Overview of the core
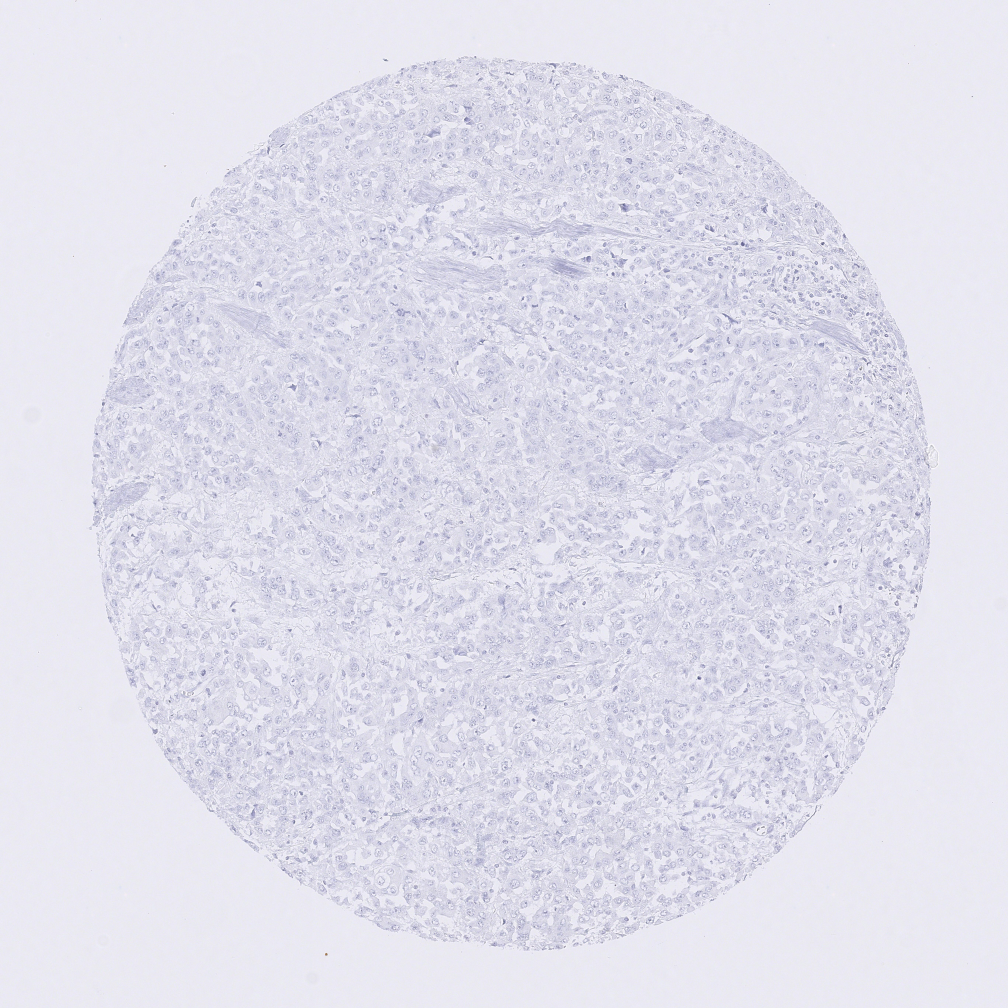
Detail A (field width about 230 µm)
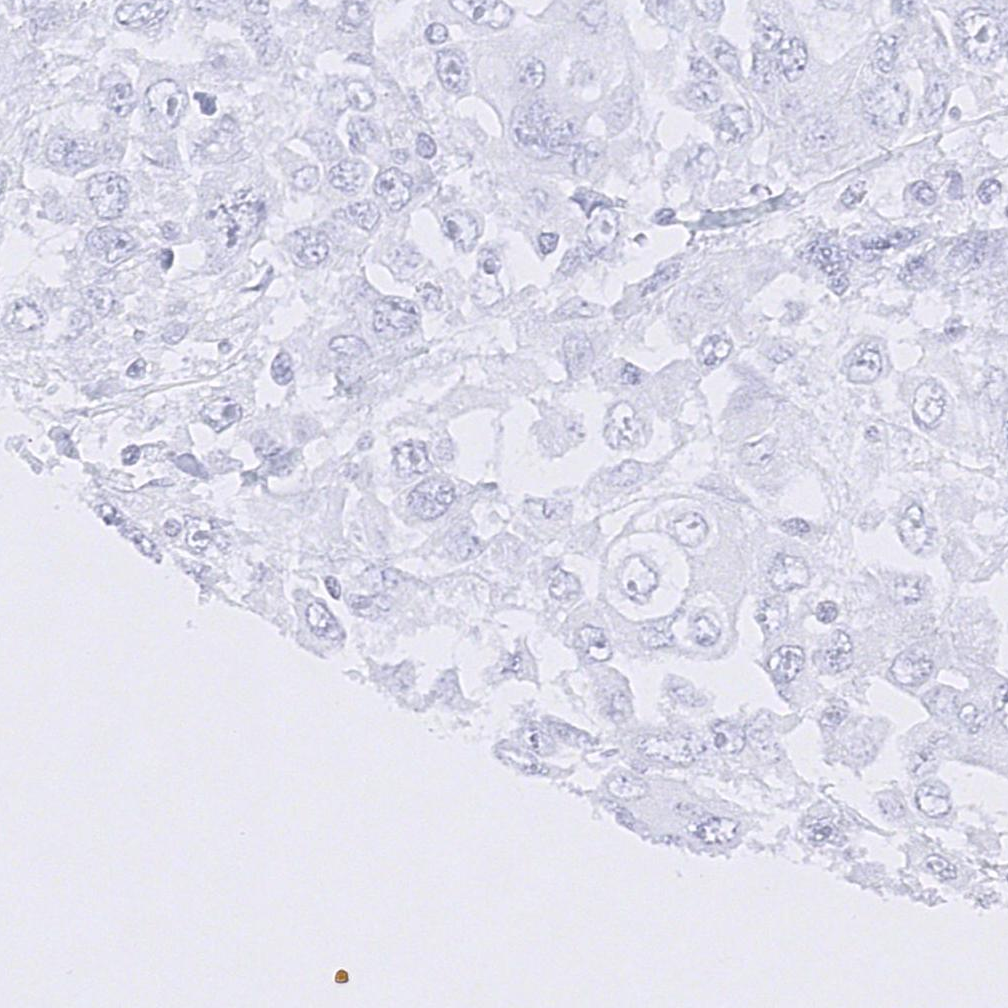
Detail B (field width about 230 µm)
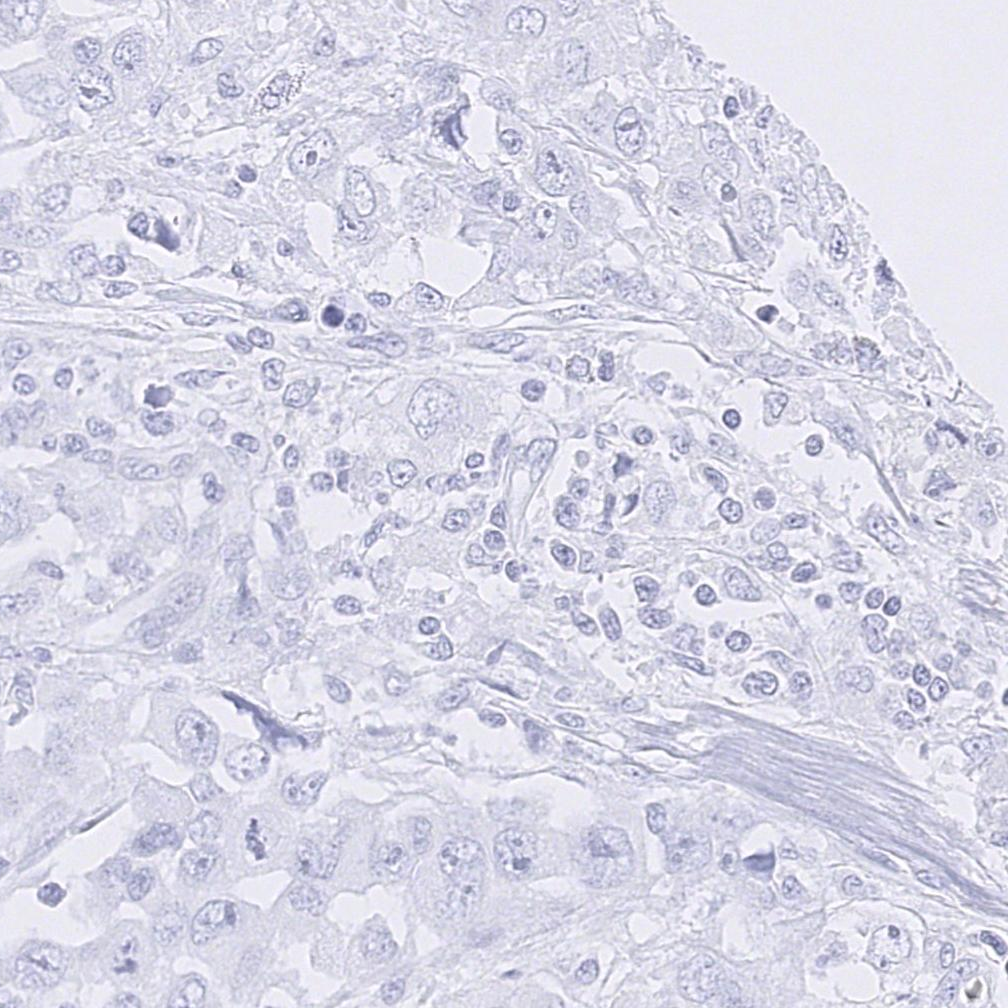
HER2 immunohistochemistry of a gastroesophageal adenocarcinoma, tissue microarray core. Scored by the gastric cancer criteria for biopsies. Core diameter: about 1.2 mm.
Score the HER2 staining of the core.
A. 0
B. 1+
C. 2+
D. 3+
A. 0